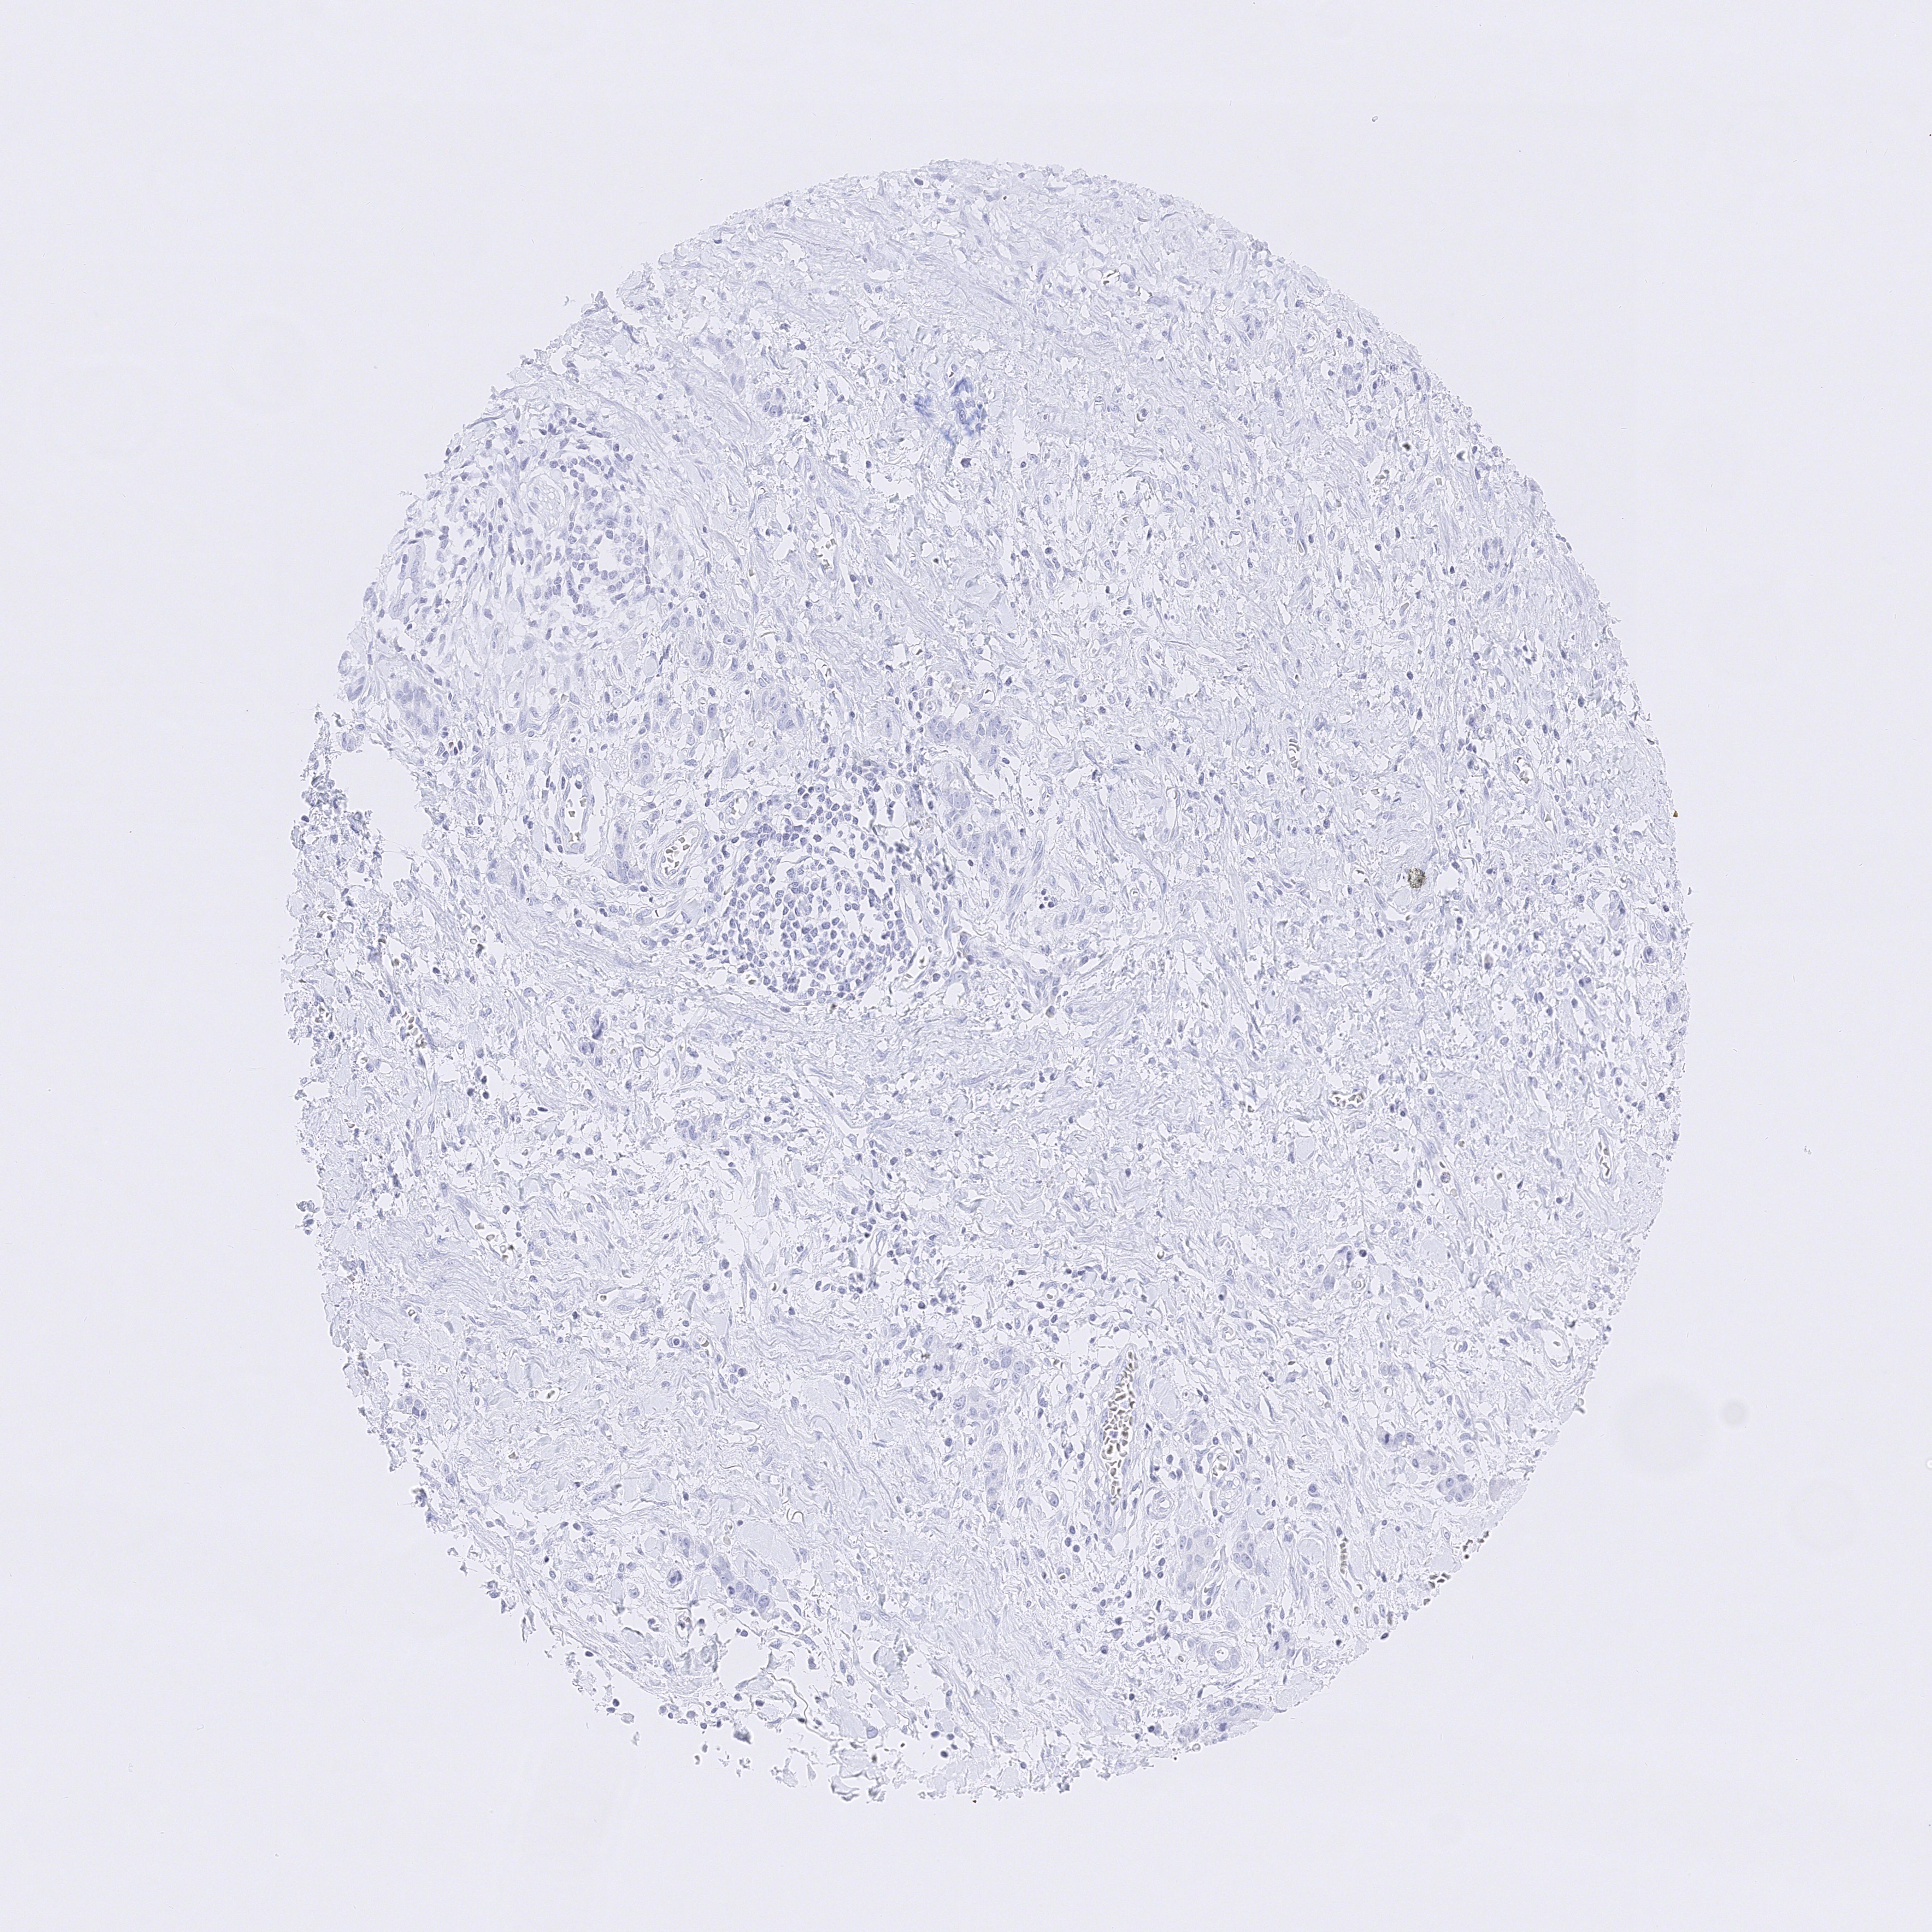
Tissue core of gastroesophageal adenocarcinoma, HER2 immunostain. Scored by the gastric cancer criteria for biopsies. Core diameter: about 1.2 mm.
{"her2_ihc_score": "0", "interpretation": "negative"}